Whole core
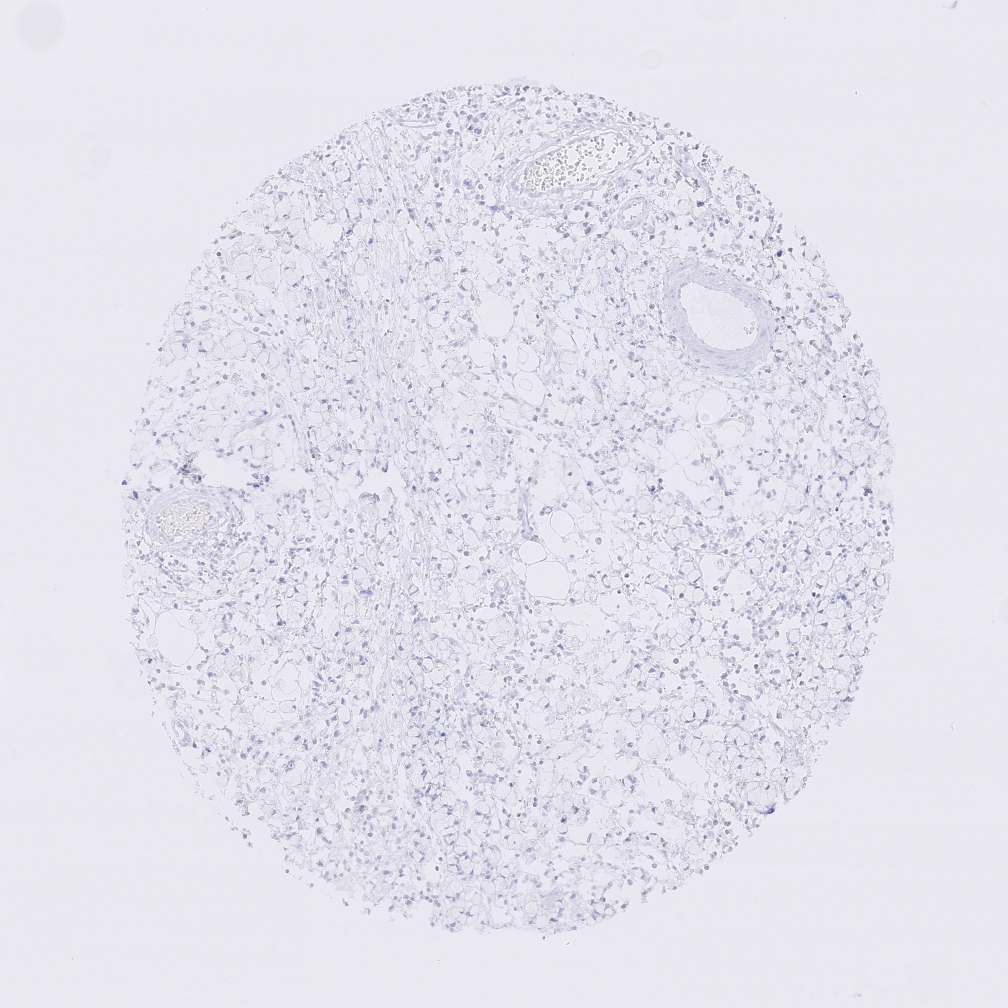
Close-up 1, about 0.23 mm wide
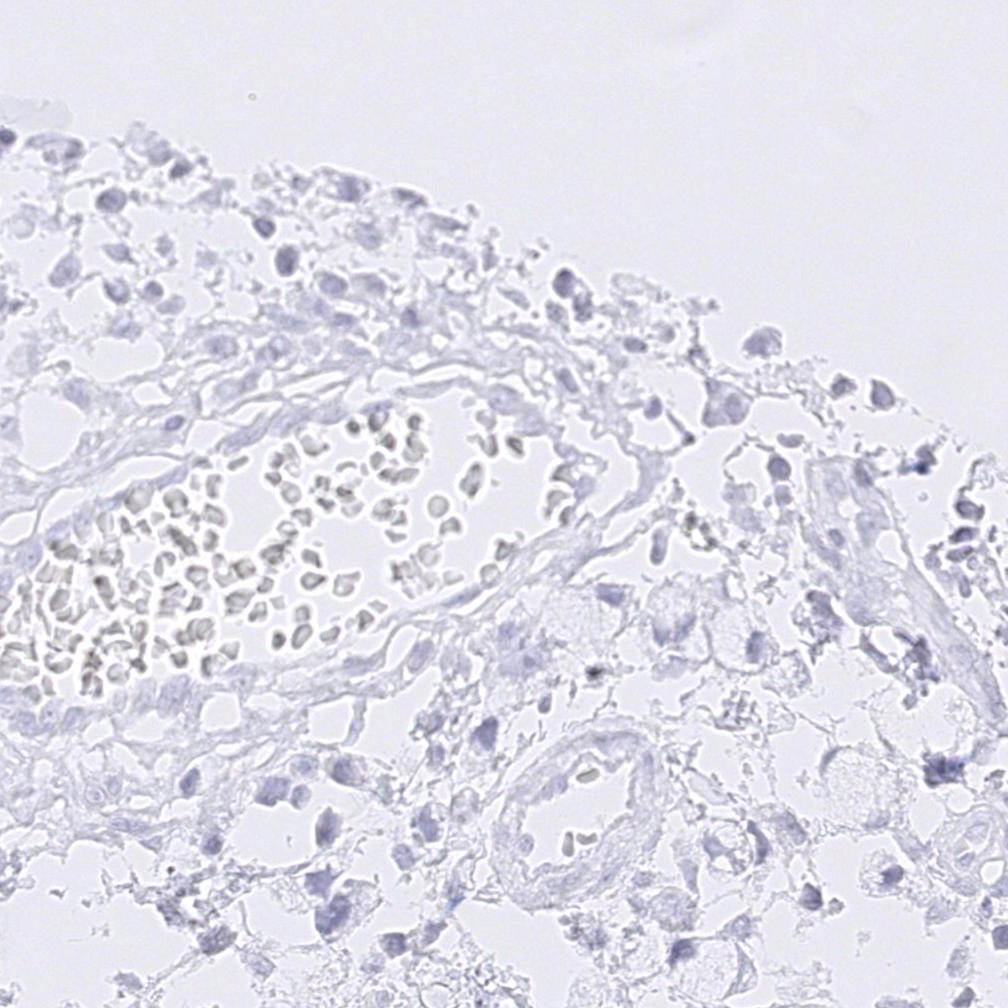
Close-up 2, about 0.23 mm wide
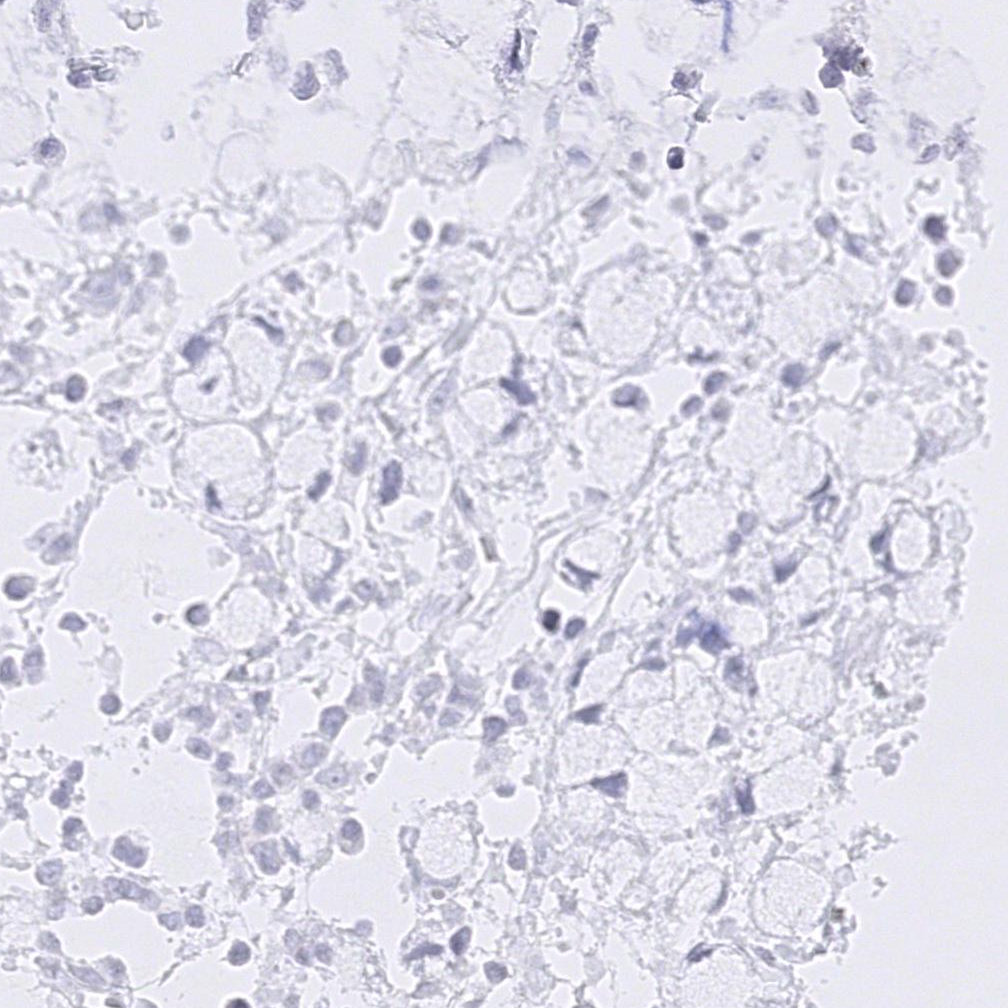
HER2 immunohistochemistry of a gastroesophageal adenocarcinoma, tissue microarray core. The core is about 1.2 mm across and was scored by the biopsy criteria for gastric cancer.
{"her2_ihc_score": "0", "interpretation": "negative"}